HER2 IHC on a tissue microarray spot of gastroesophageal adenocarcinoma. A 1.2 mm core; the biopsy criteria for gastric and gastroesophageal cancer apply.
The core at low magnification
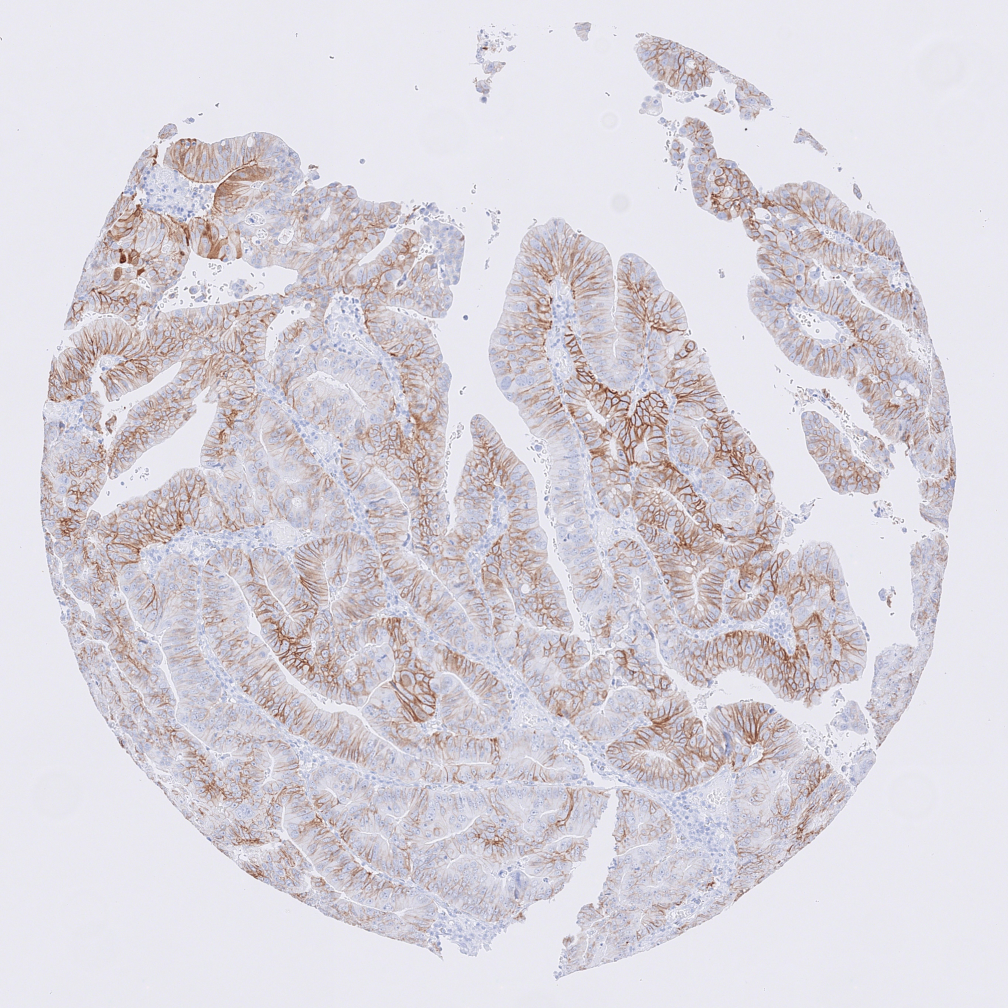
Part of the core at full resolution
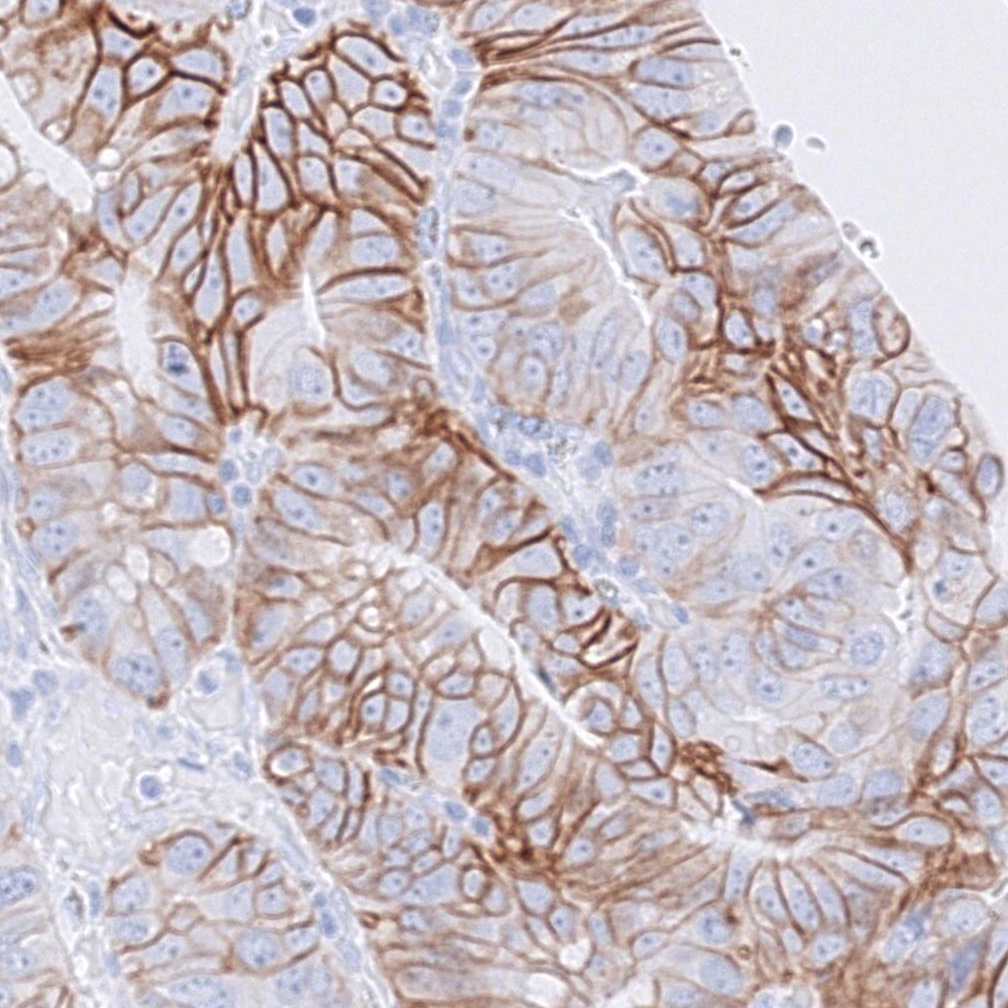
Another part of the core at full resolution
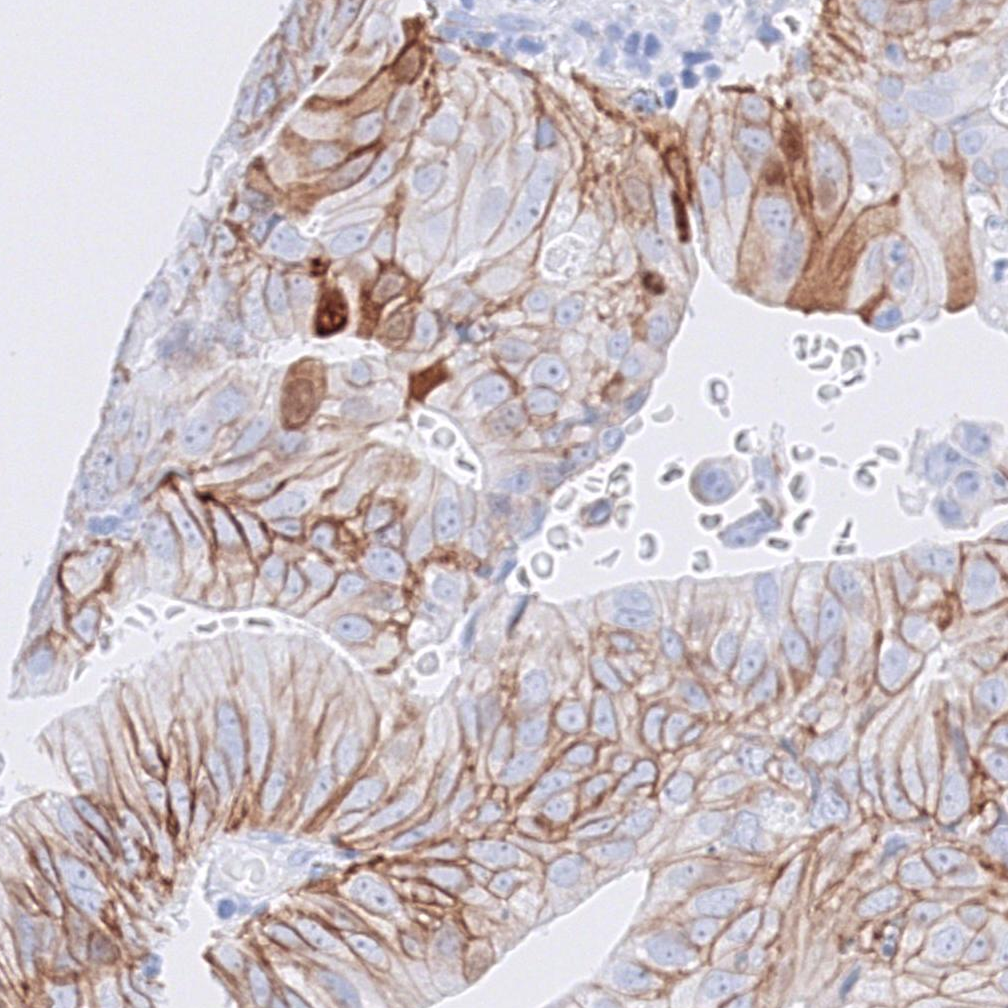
HER2 IHC score 3+, defined as strong complete, basolateral or lateral membrane staining in a group of at least 5 tumor cells. The result is positive.